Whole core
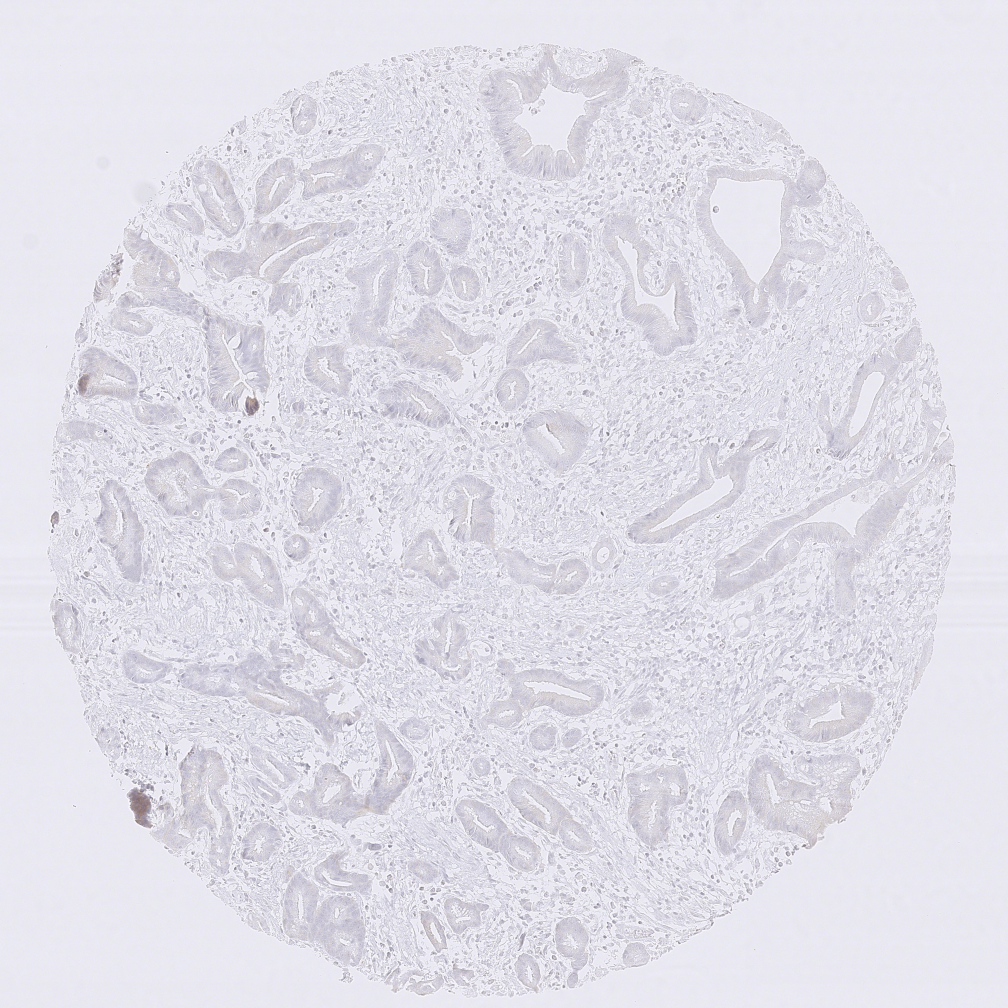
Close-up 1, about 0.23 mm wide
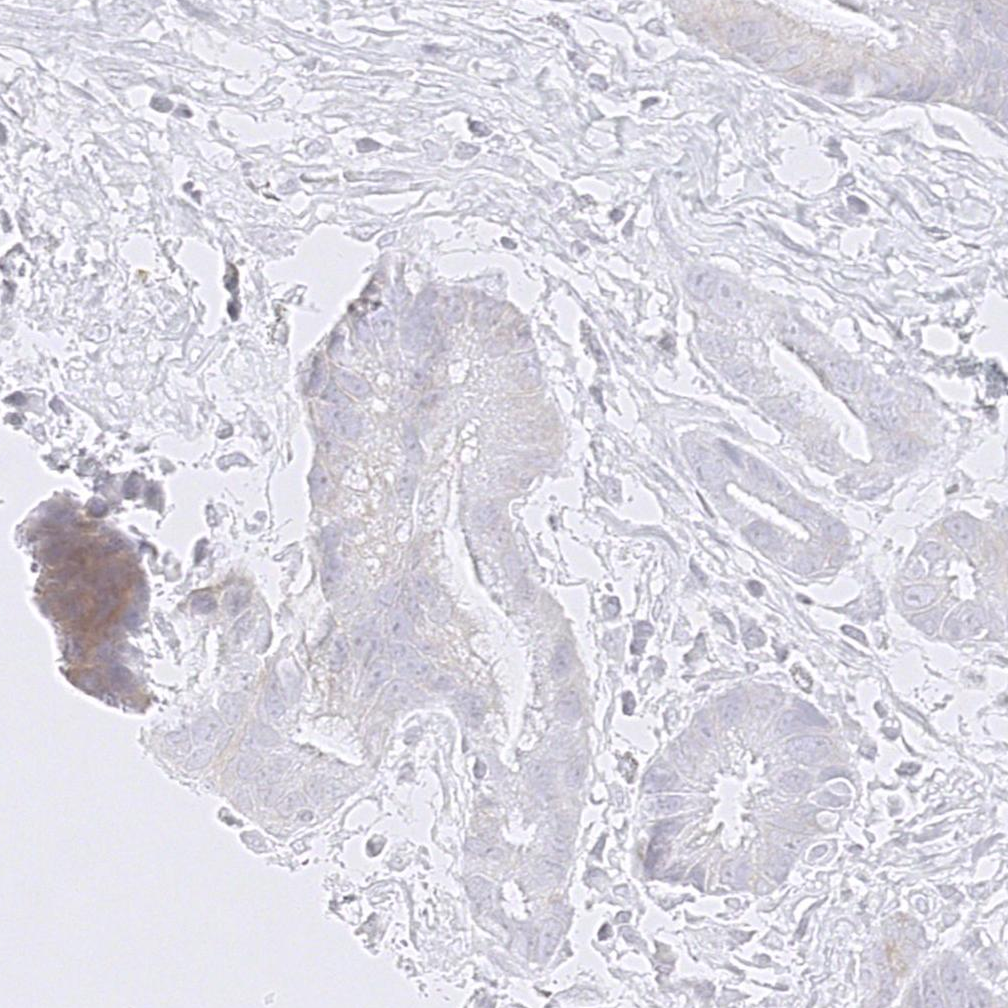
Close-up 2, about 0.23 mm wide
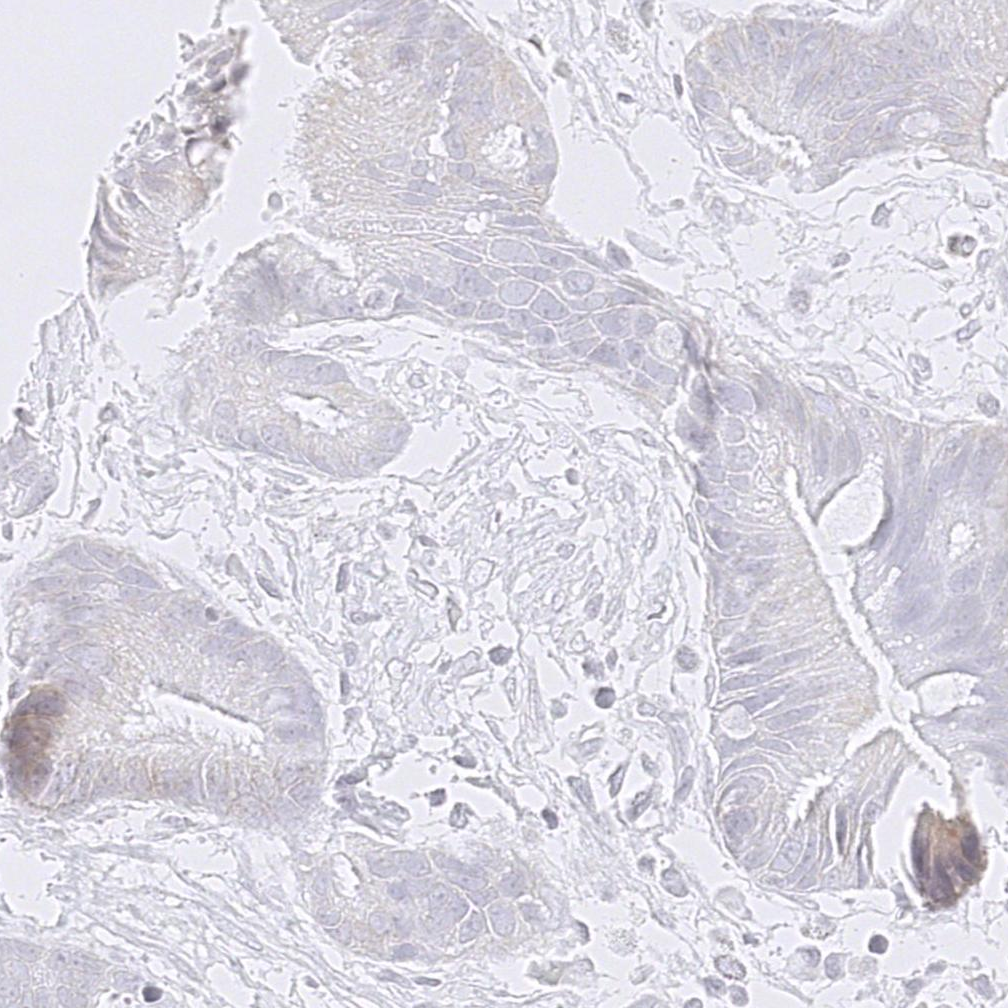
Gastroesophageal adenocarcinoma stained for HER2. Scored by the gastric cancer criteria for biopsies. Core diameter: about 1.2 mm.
IHC score 0, negative.